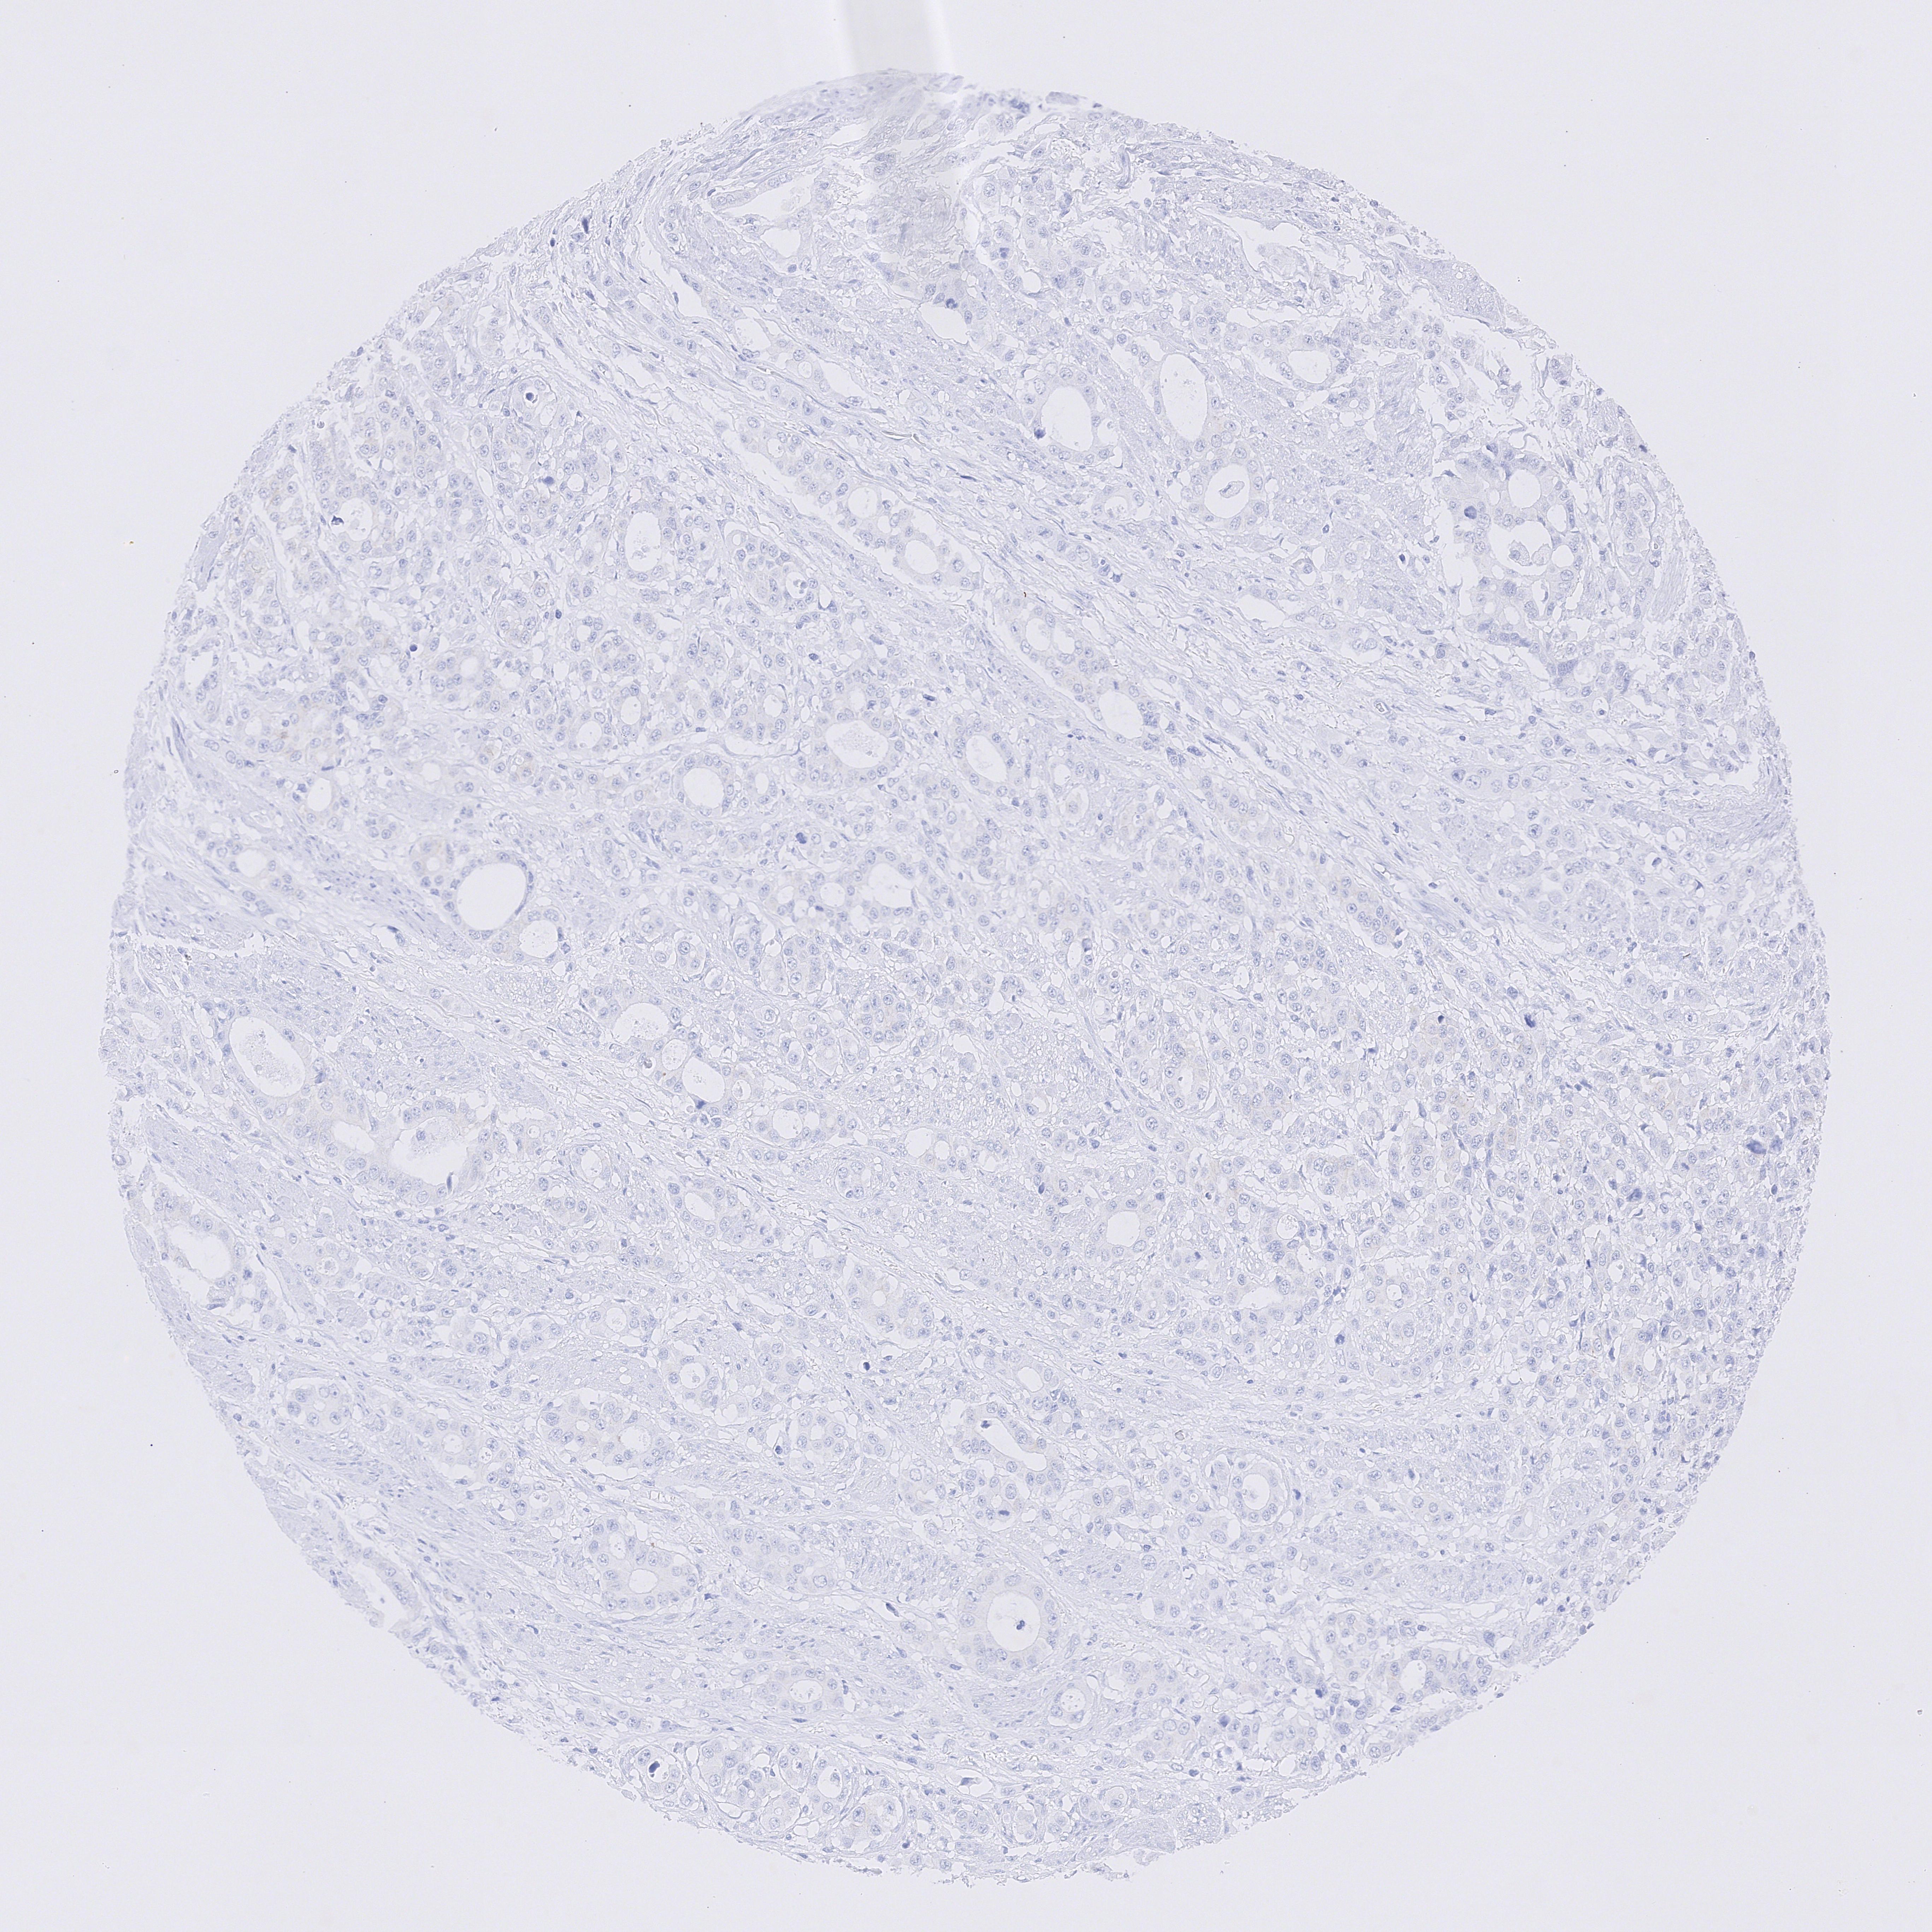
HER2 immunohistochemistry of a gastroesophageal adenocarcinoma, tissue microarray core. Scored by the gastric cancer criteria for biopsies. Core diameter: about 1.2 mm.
IHC score: 0, negative. This score means no membrane staining, or staining in fewer than 5 tumor cells.